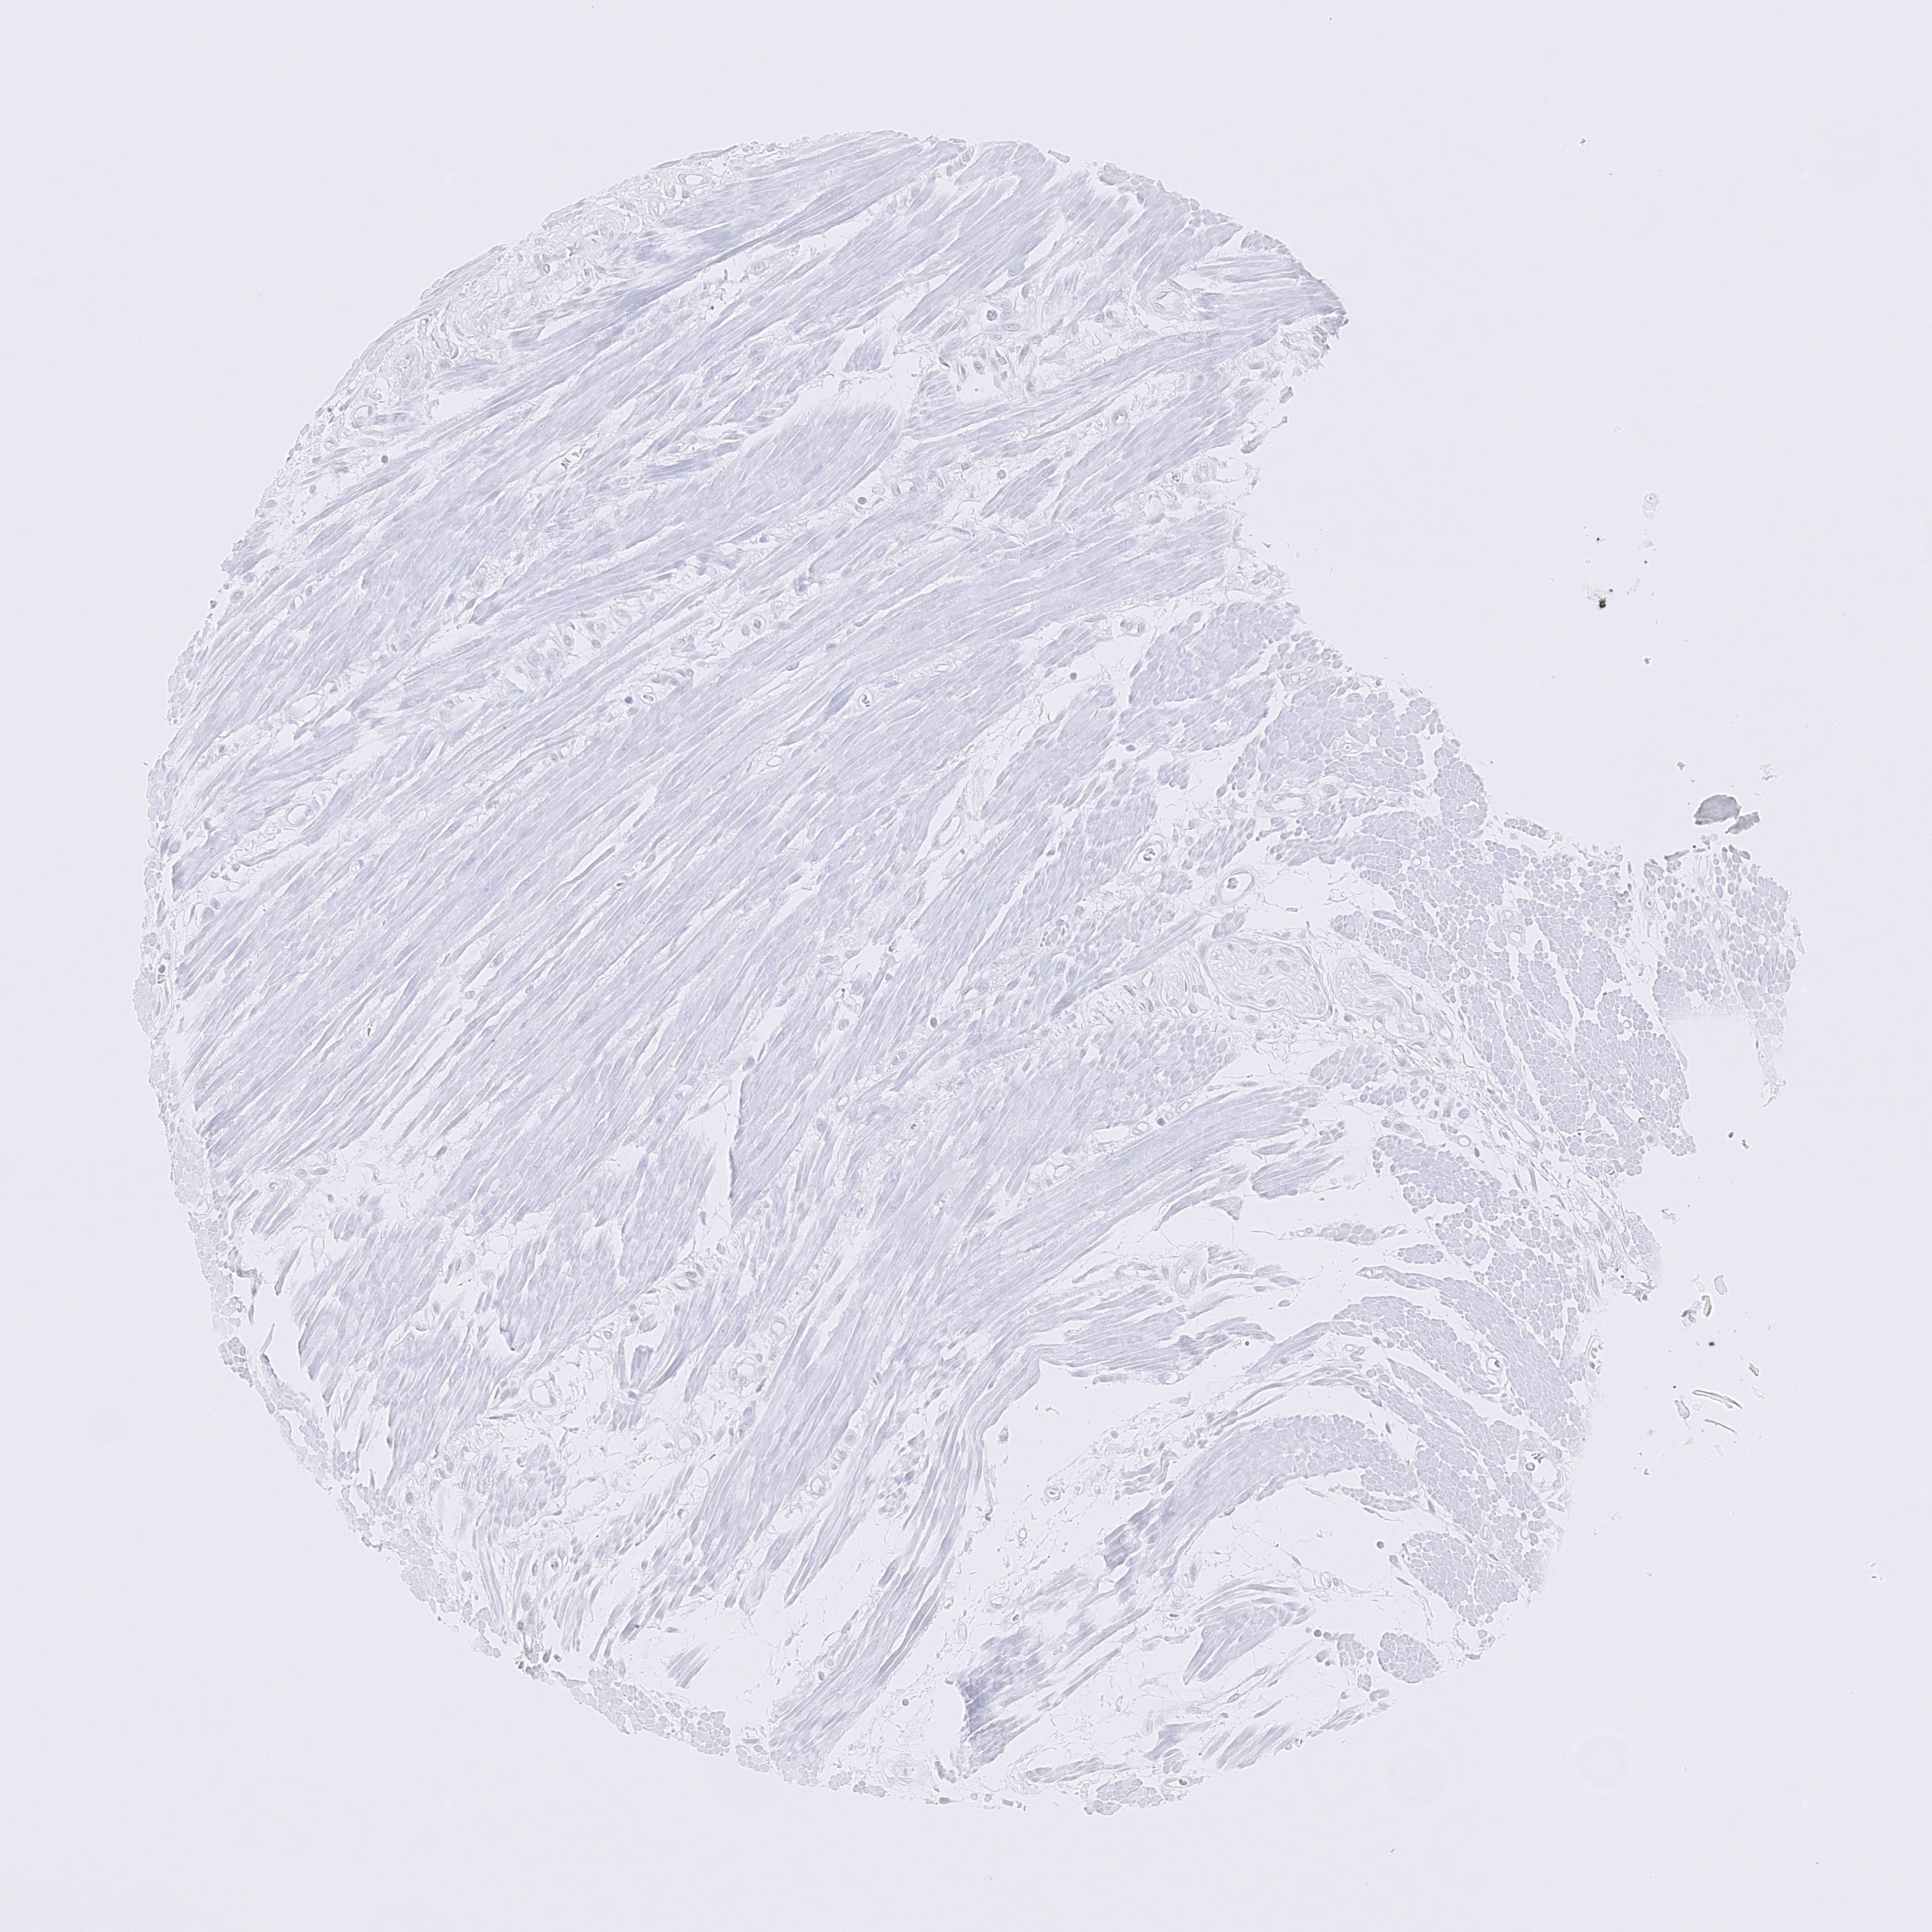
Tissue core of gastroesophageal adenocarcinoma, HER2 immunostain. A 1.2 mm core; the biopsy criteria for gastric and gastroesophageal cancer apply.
IHC score: 0, negative. This score means no group of 5 or more tumor cells with membrane staining.